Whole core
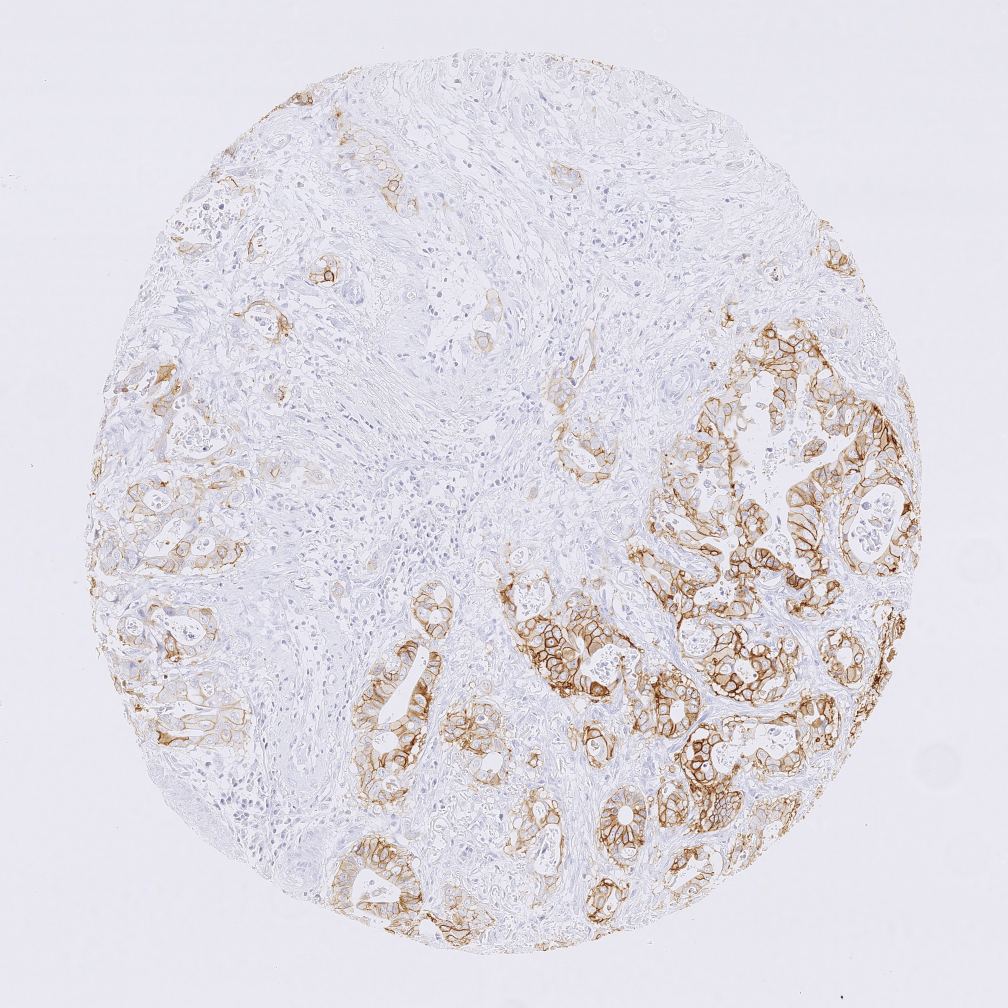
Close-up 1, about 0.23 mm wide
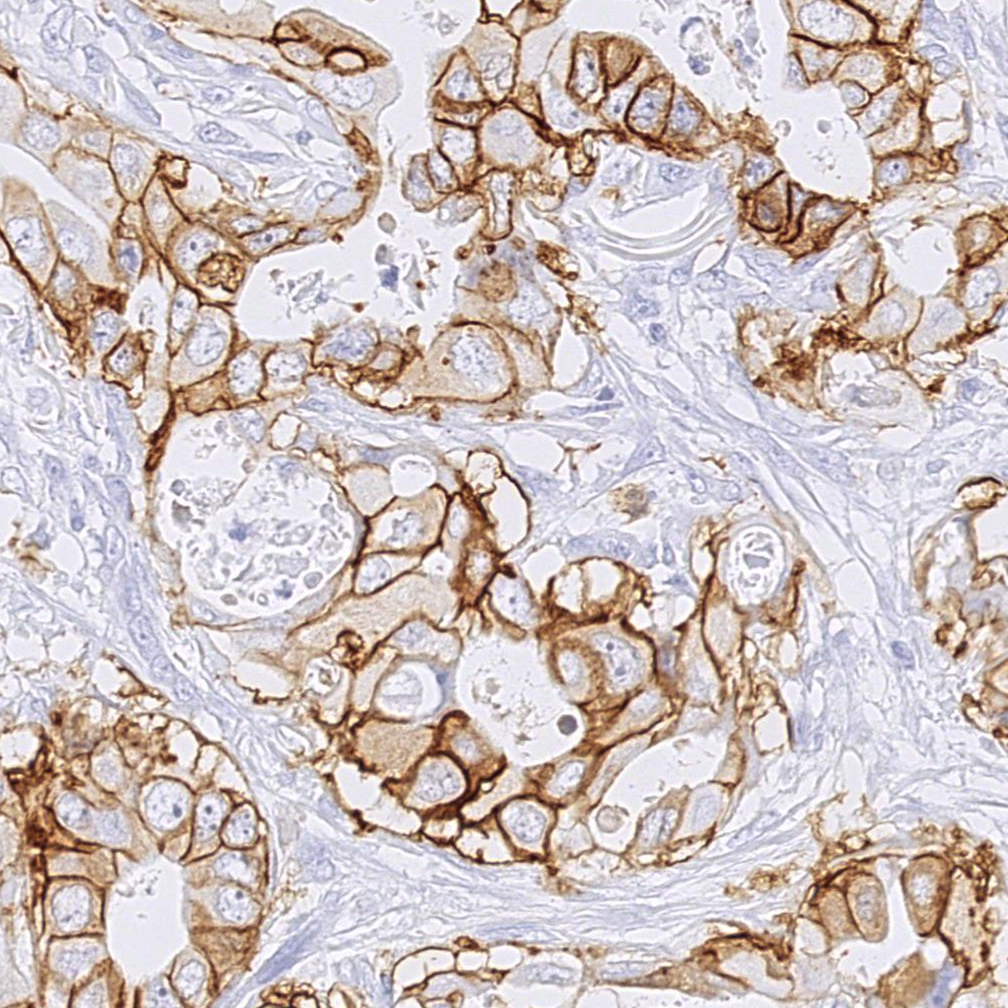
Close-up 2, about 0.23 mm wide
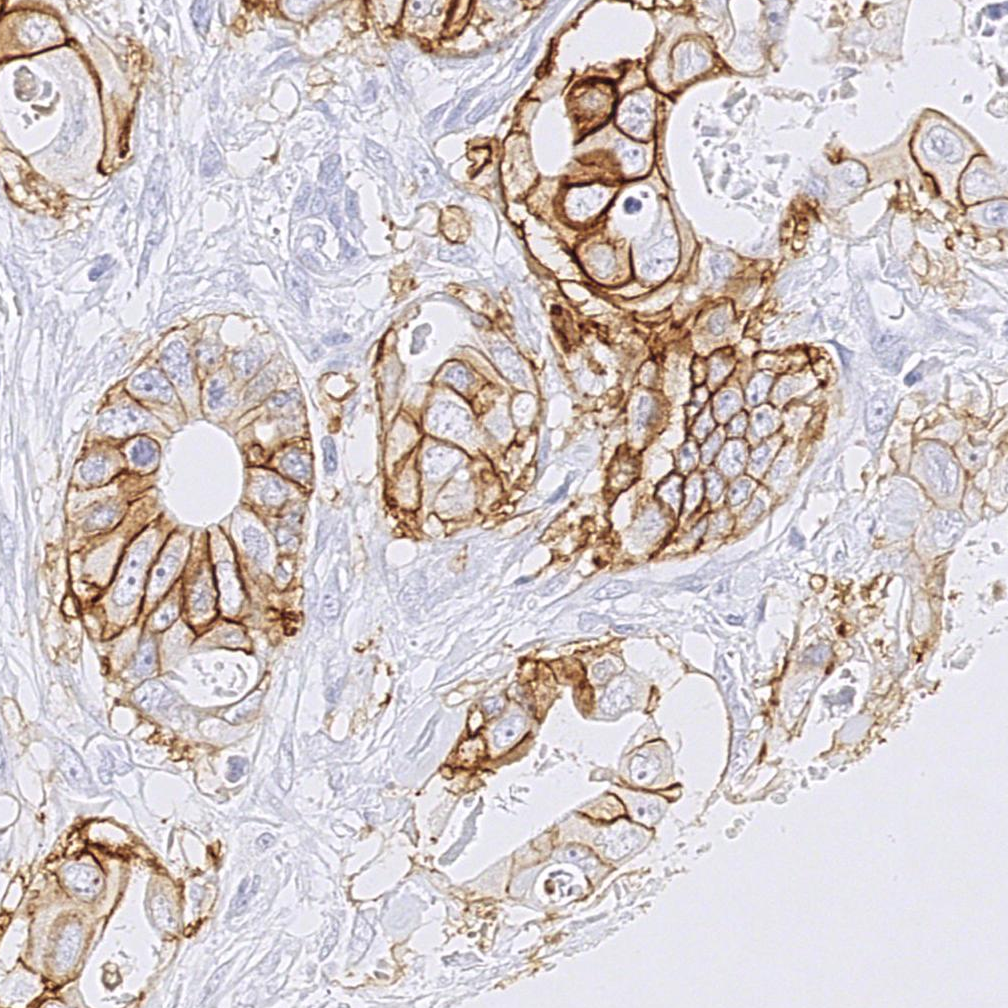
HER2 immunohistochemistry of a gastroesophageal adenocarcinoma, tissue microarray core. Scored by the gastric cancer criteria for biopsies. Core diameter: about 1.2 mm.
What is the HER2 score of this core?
Score 3+, which is positive.